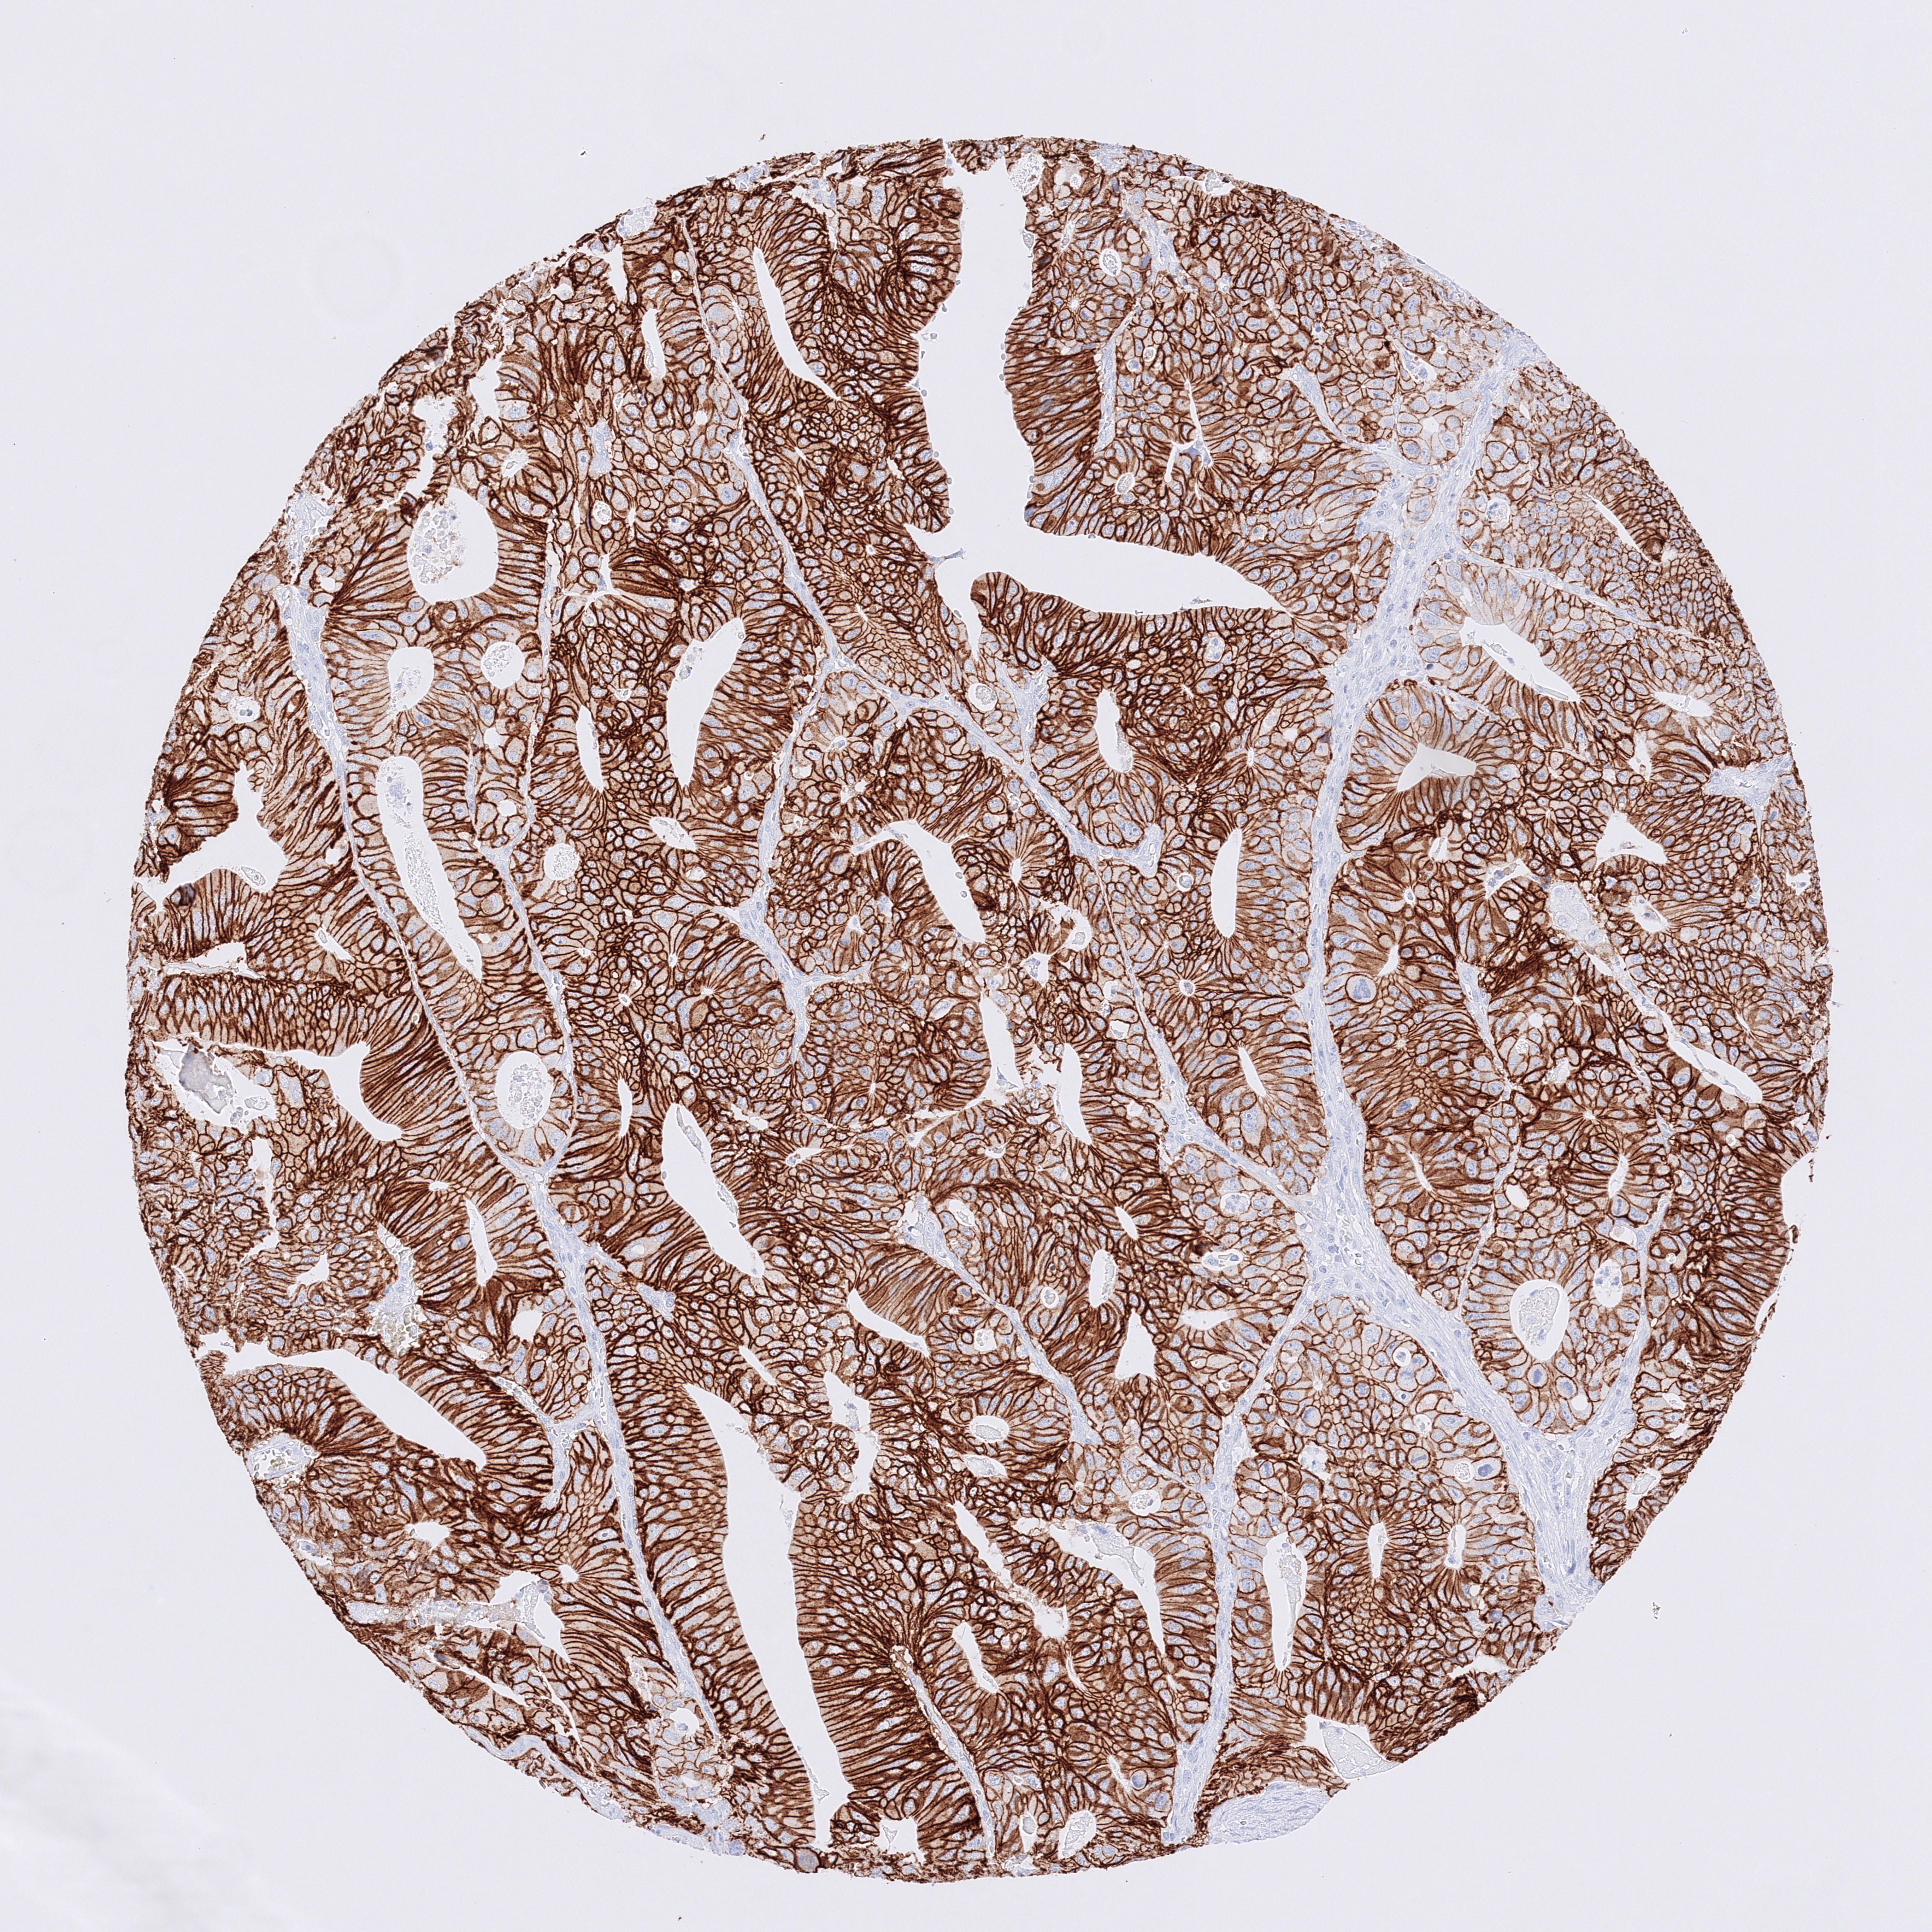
Tissue core of gastroesophageal adenocarcinoma, HER2 immunostain.
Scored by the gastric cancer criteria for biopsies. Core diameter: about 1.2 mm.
HER2 score: 3+
Interpretation: positive